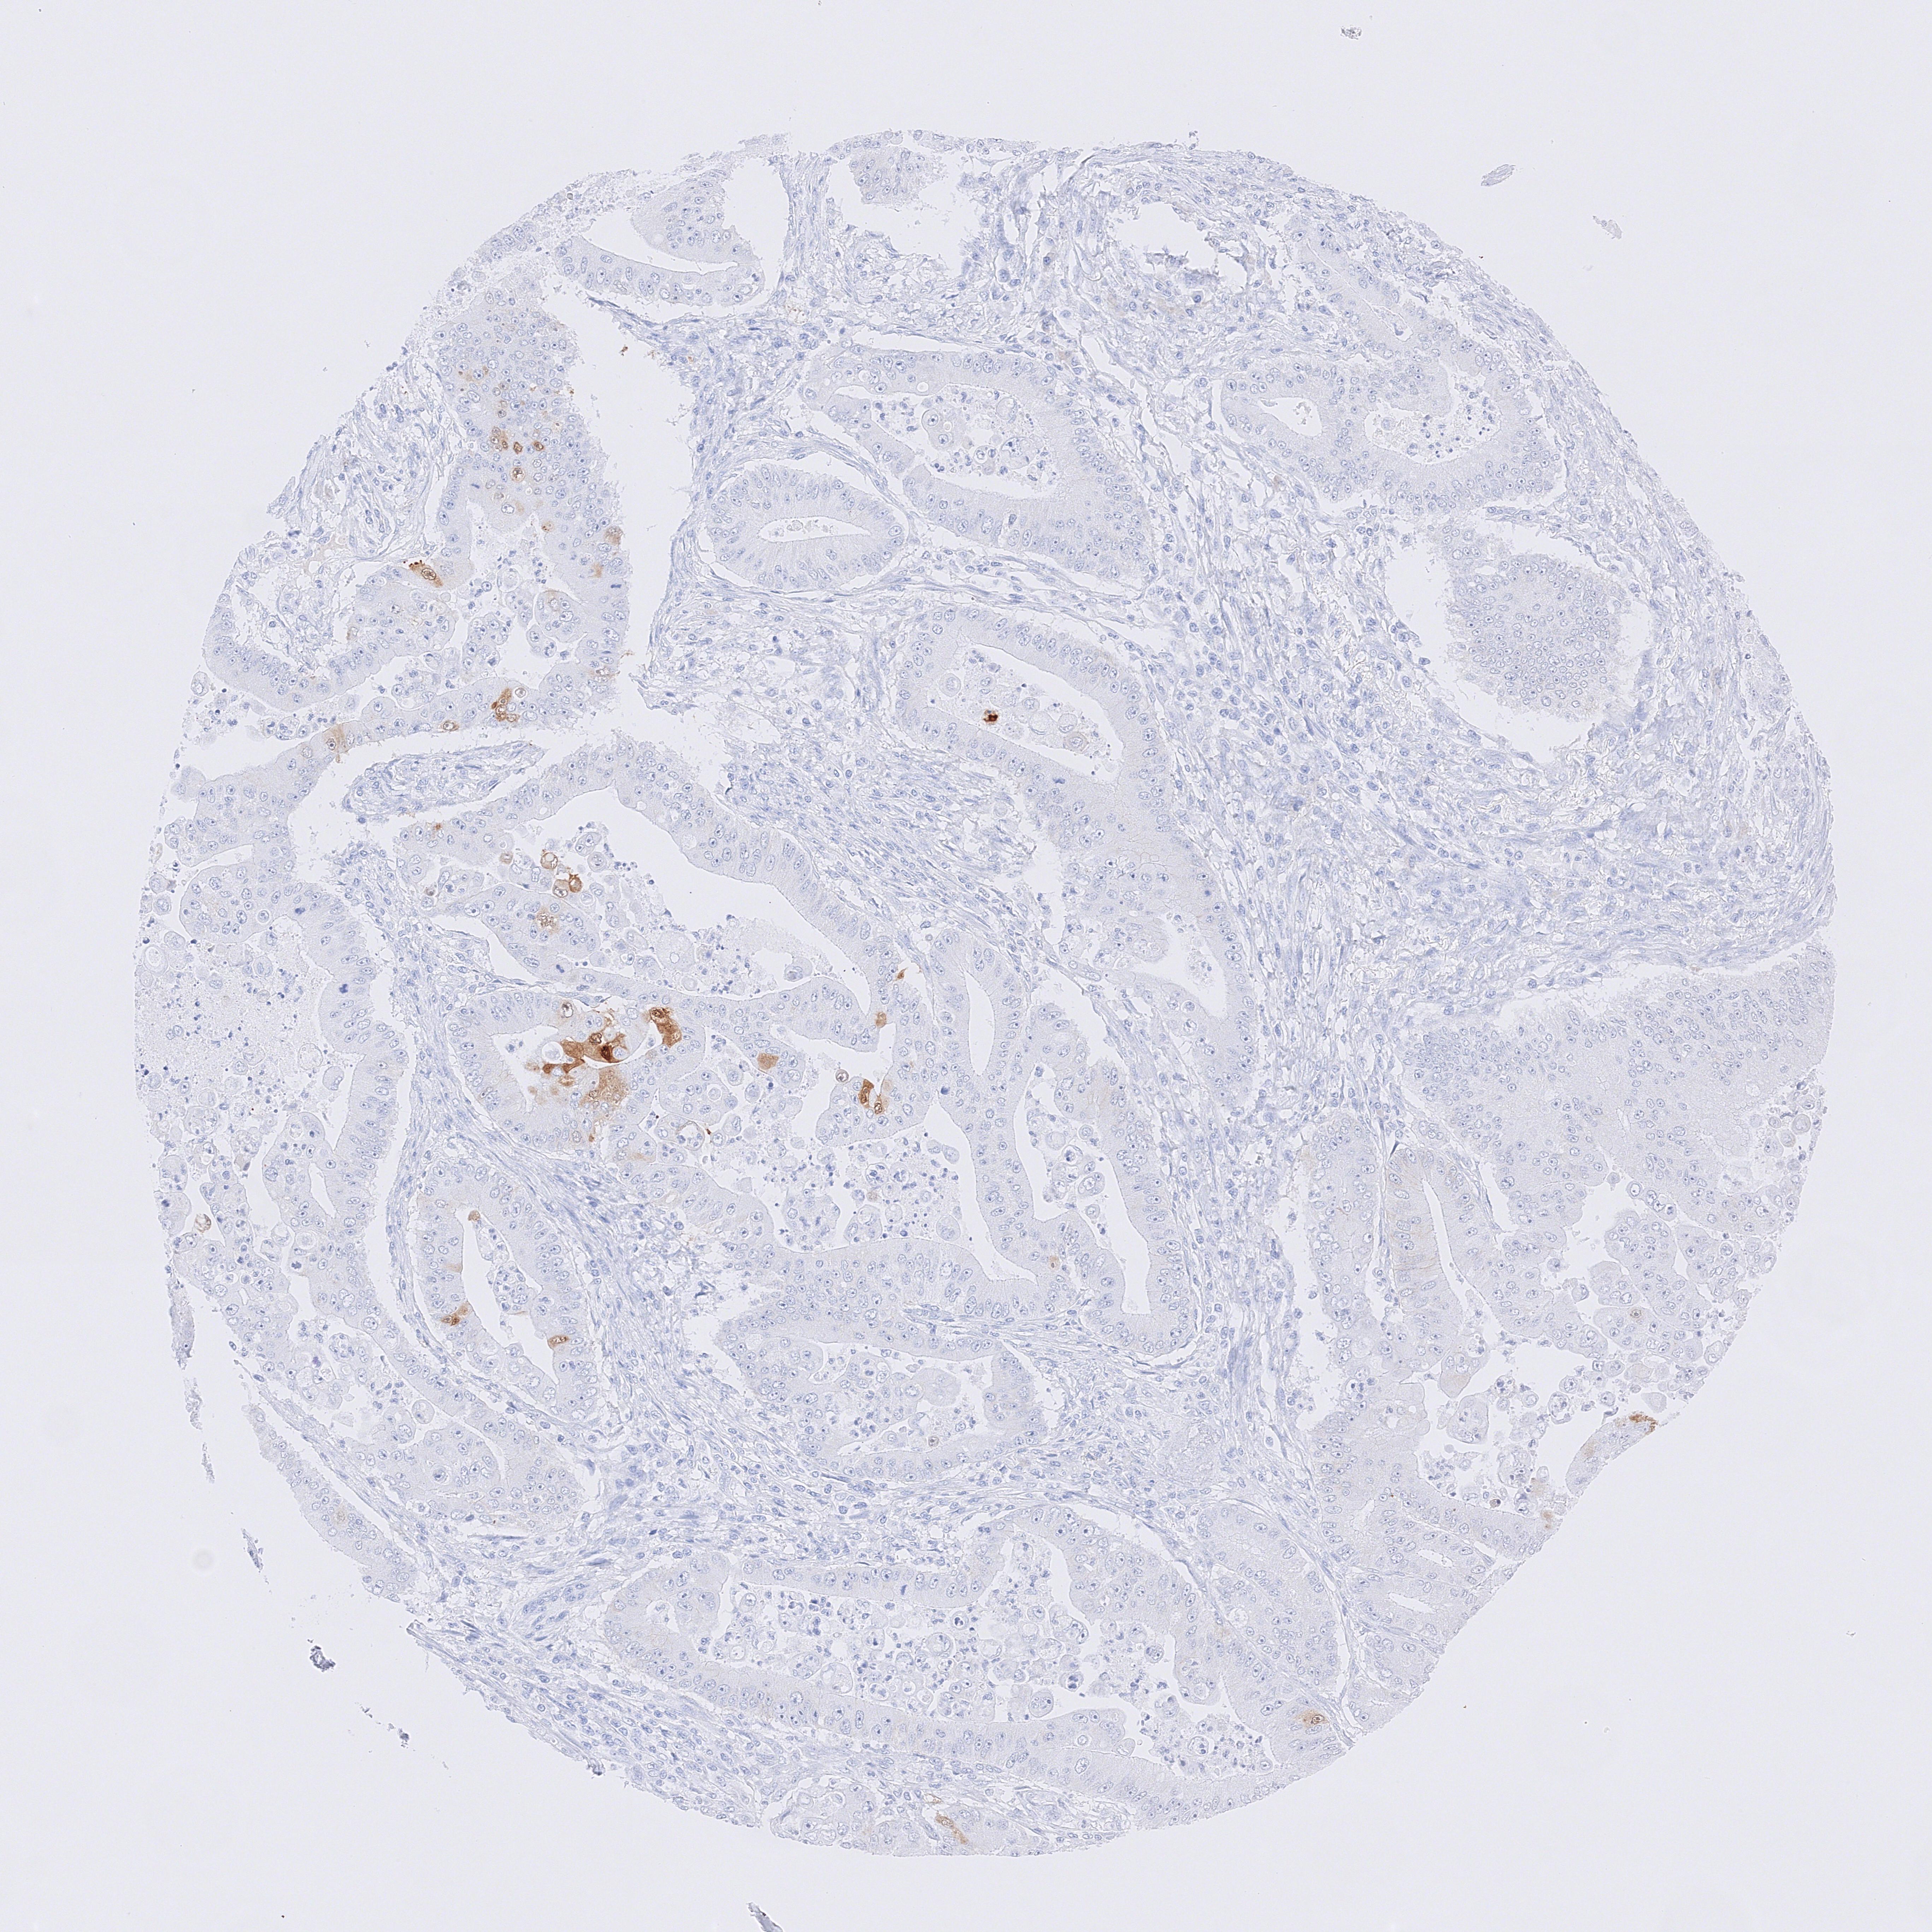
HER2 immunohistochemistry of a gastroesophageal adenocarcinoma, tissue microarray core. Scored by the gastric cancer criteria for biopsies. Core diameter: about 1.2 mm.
HER2 status: negative